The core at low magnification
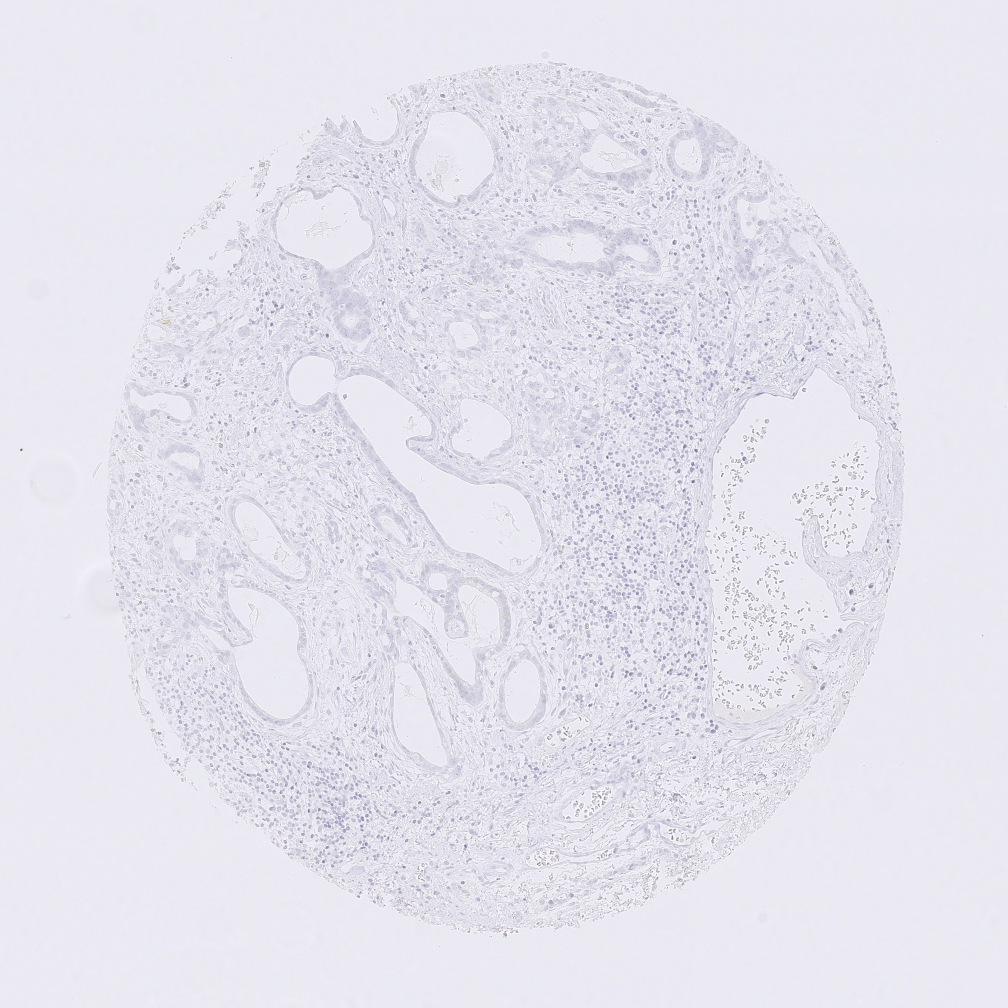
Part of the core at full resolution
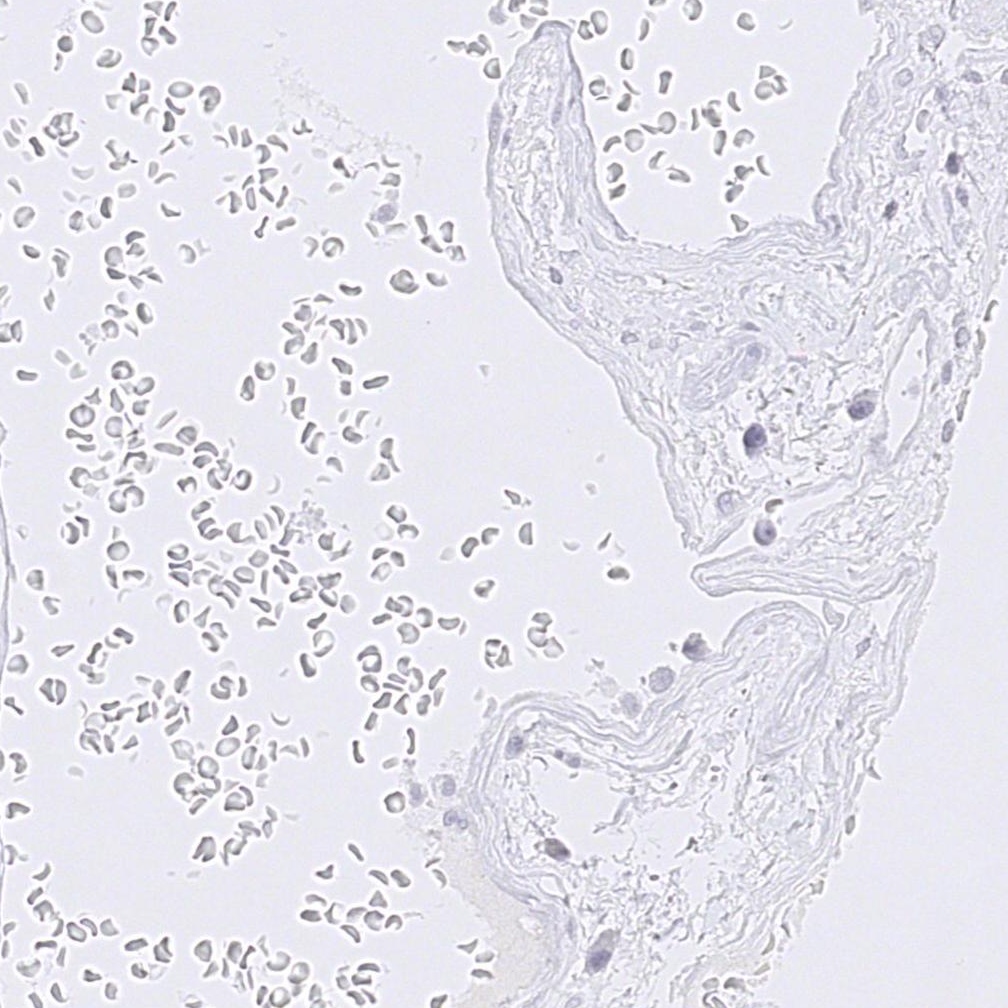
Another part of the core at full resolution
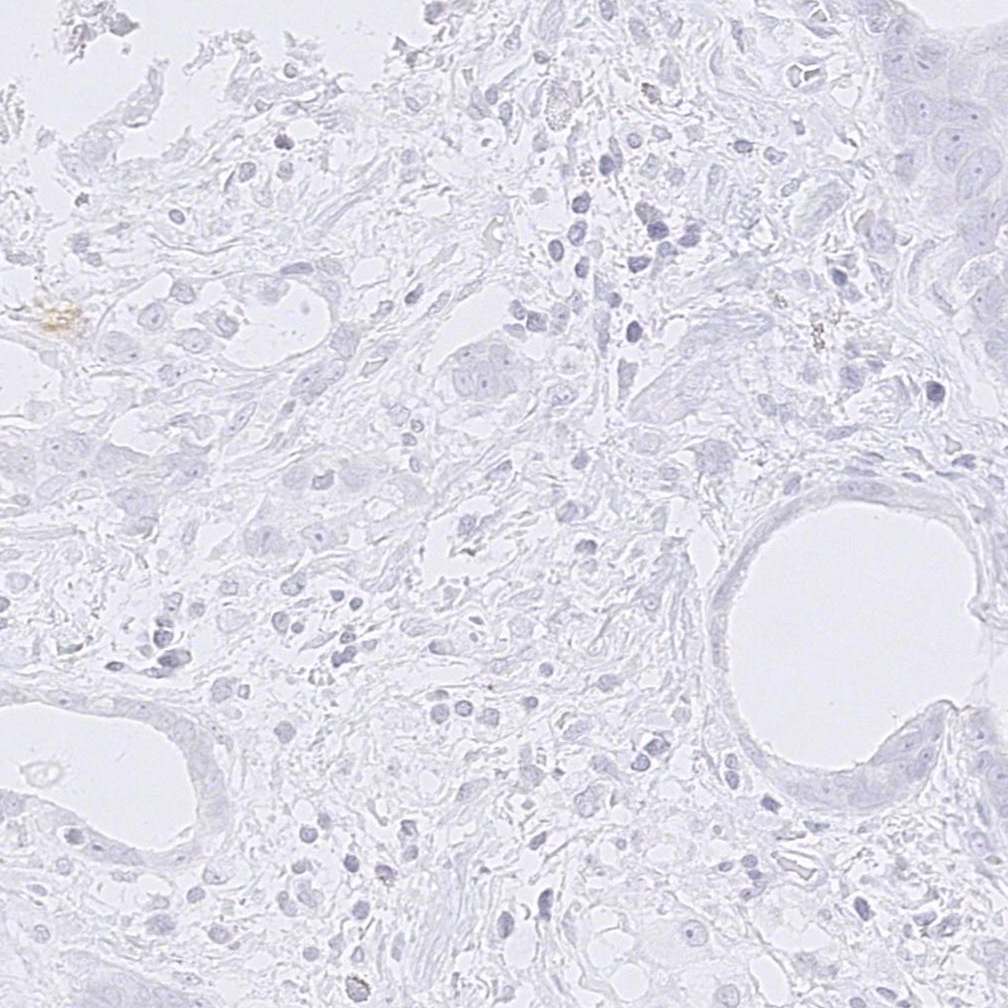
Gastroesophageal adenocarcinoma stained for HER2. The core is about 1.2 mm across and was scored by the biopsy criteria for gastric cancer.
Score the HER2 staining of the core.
Score 0, which is negative.